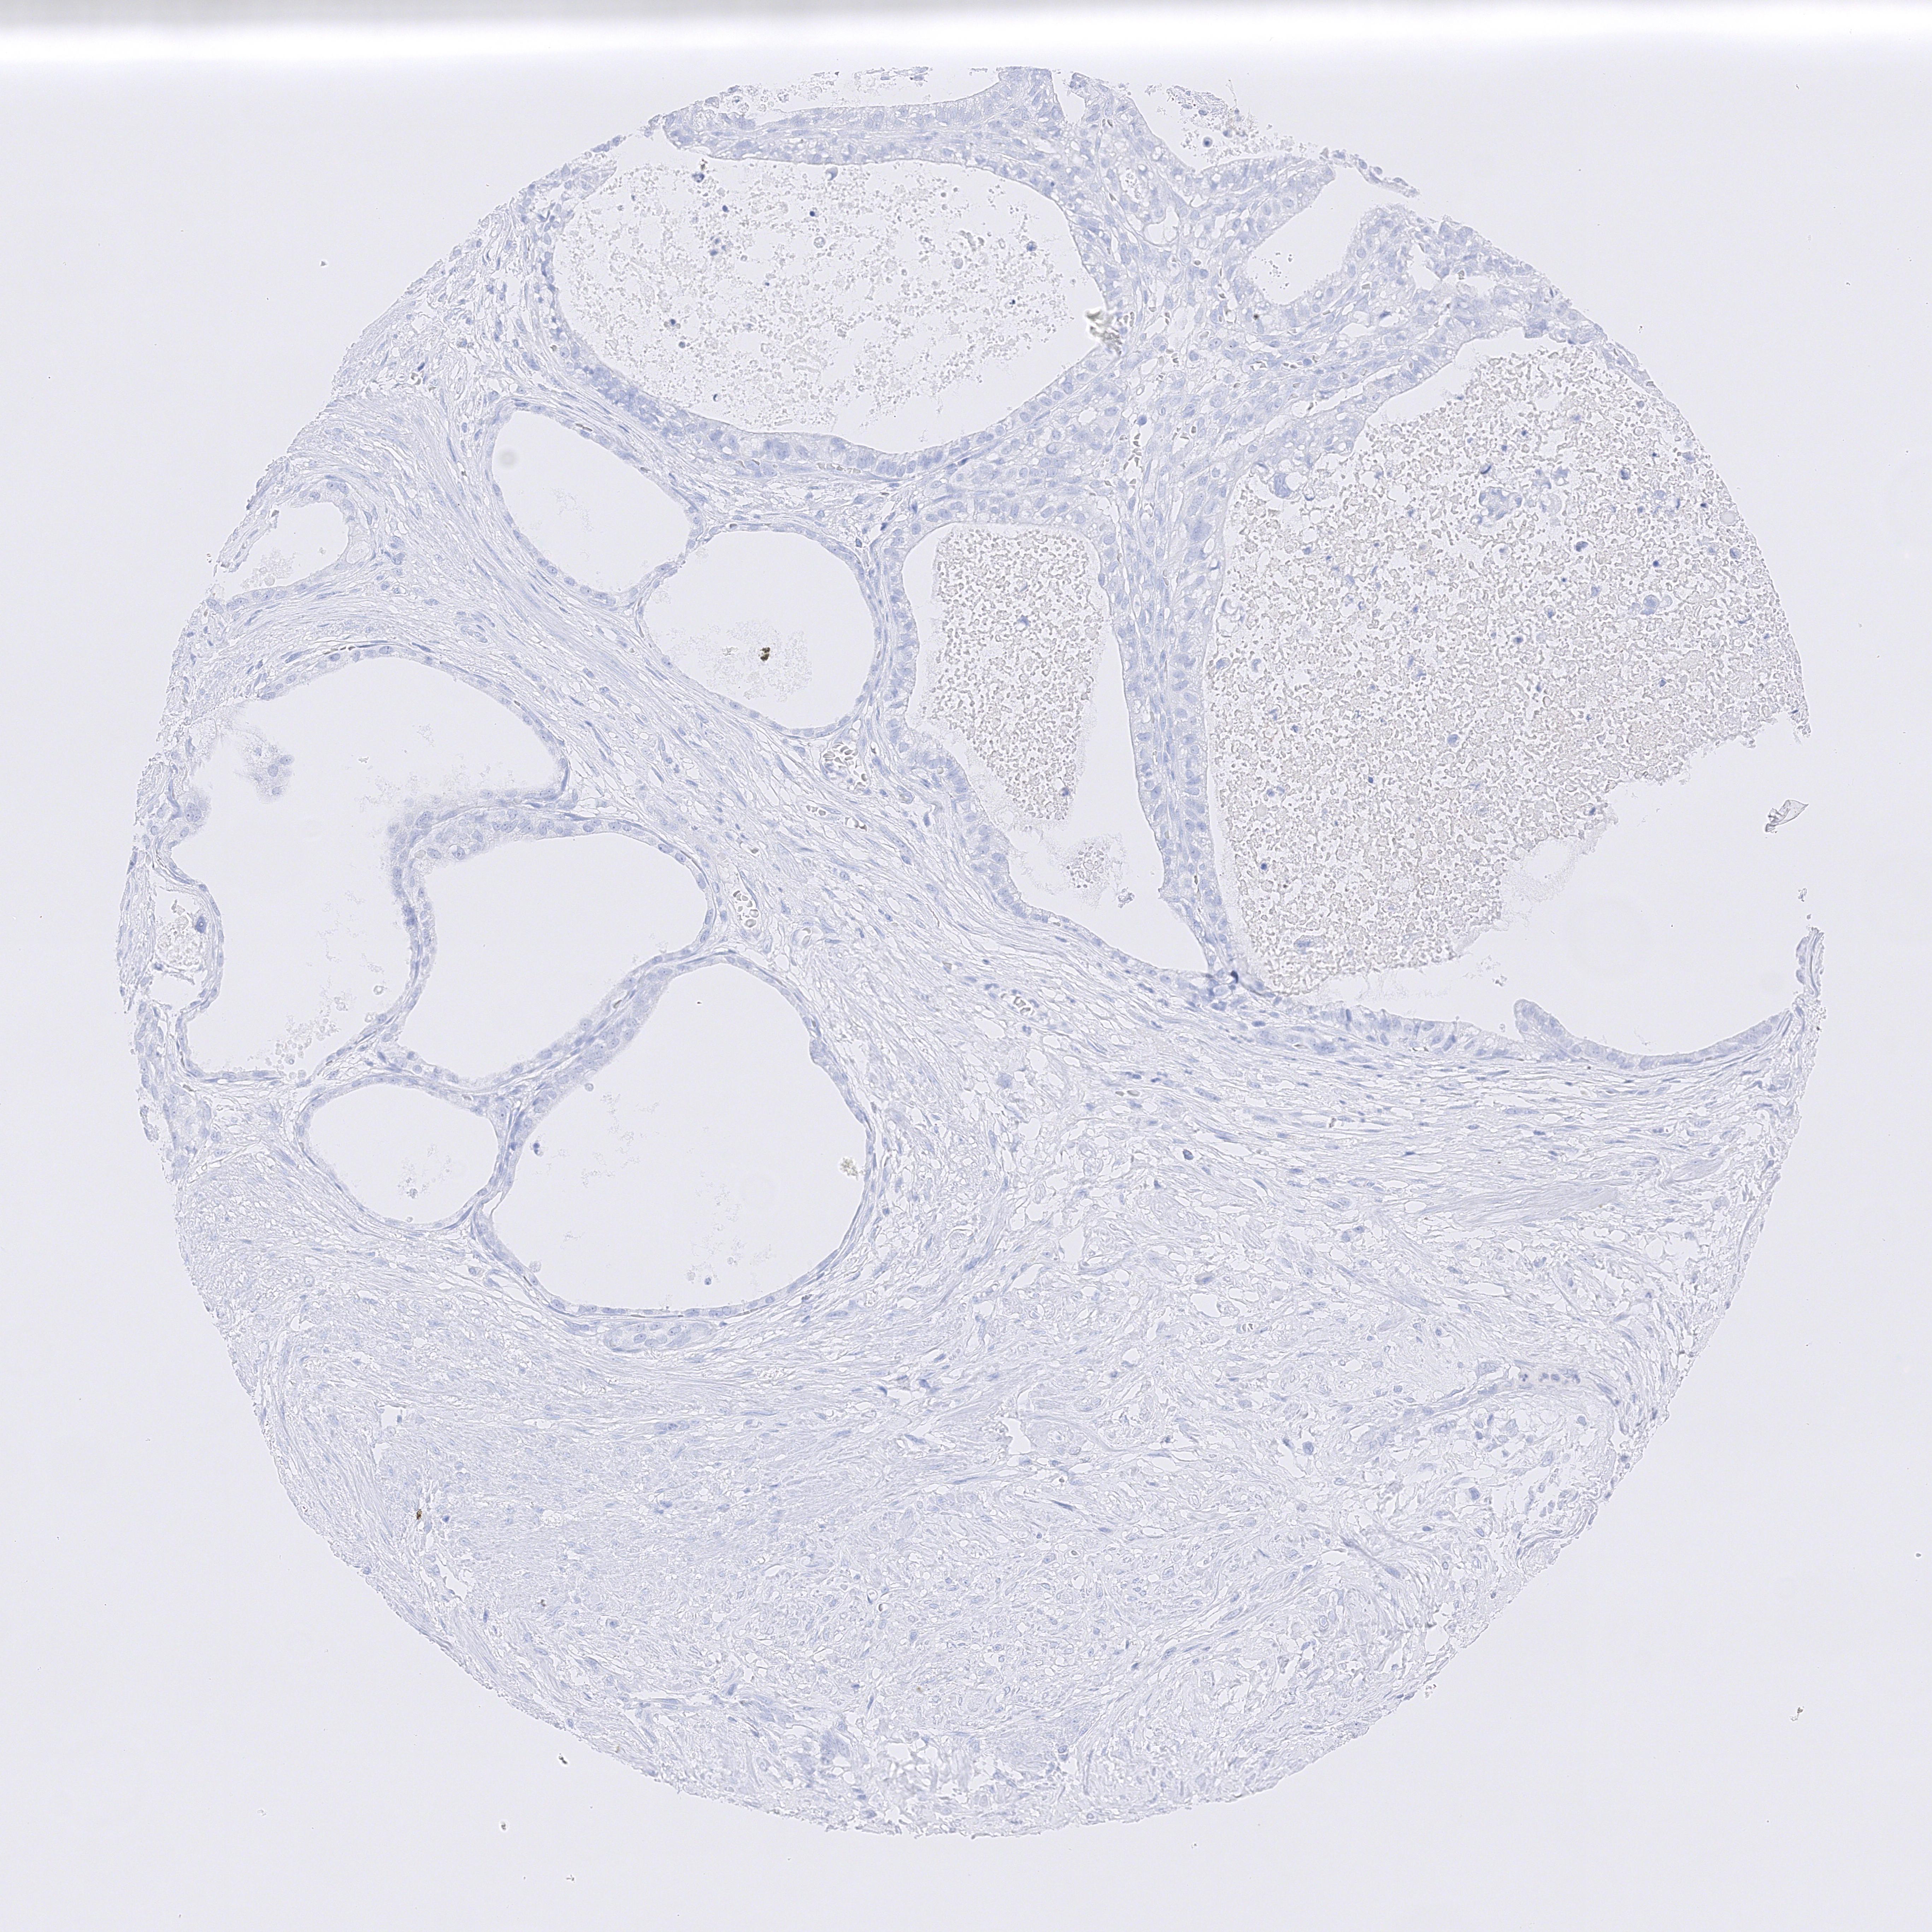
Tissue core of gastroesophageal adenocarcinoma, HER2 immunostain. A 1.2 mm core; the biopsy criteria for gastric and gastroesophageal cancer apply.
IHC score 0, negative.